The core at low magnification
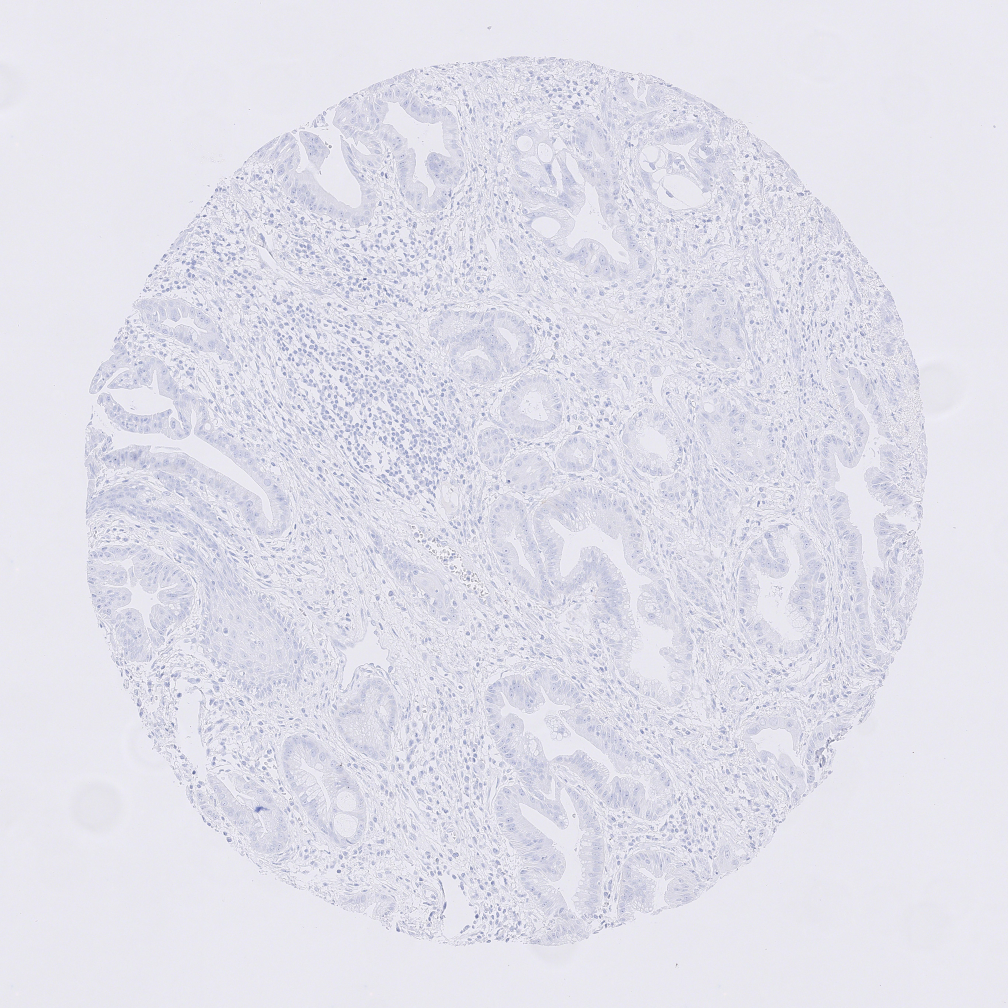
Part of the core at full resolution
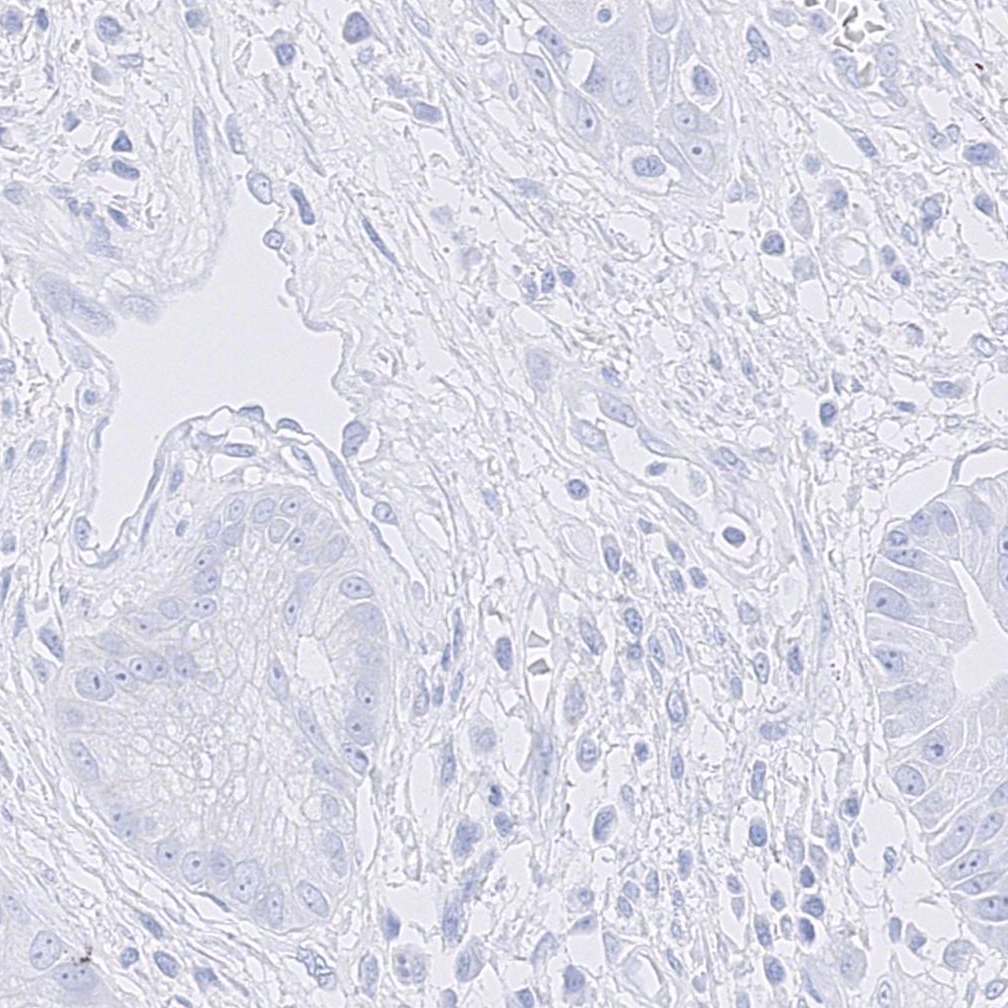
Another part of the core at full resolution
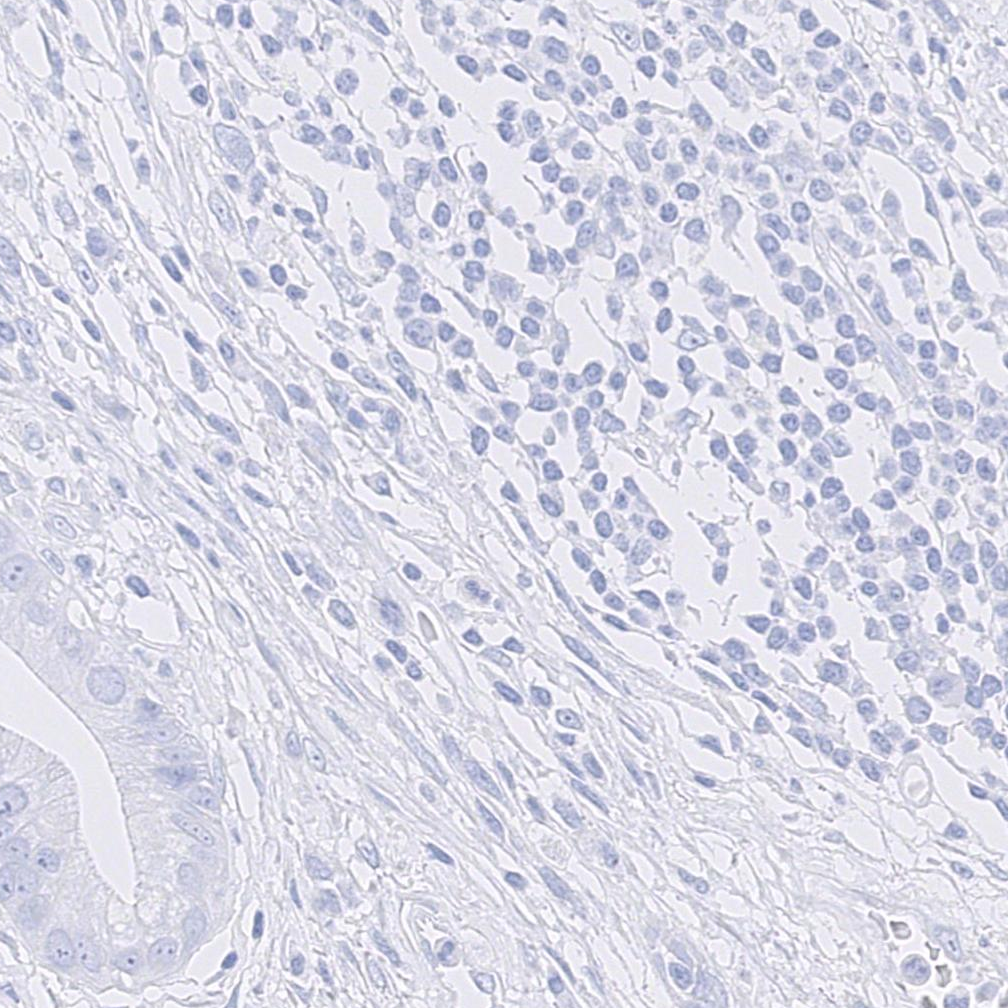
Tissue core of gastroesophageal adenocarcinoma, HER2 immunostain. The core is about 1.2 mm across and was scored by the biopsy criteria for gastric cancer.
IHC score: 0
Interpretation: negative